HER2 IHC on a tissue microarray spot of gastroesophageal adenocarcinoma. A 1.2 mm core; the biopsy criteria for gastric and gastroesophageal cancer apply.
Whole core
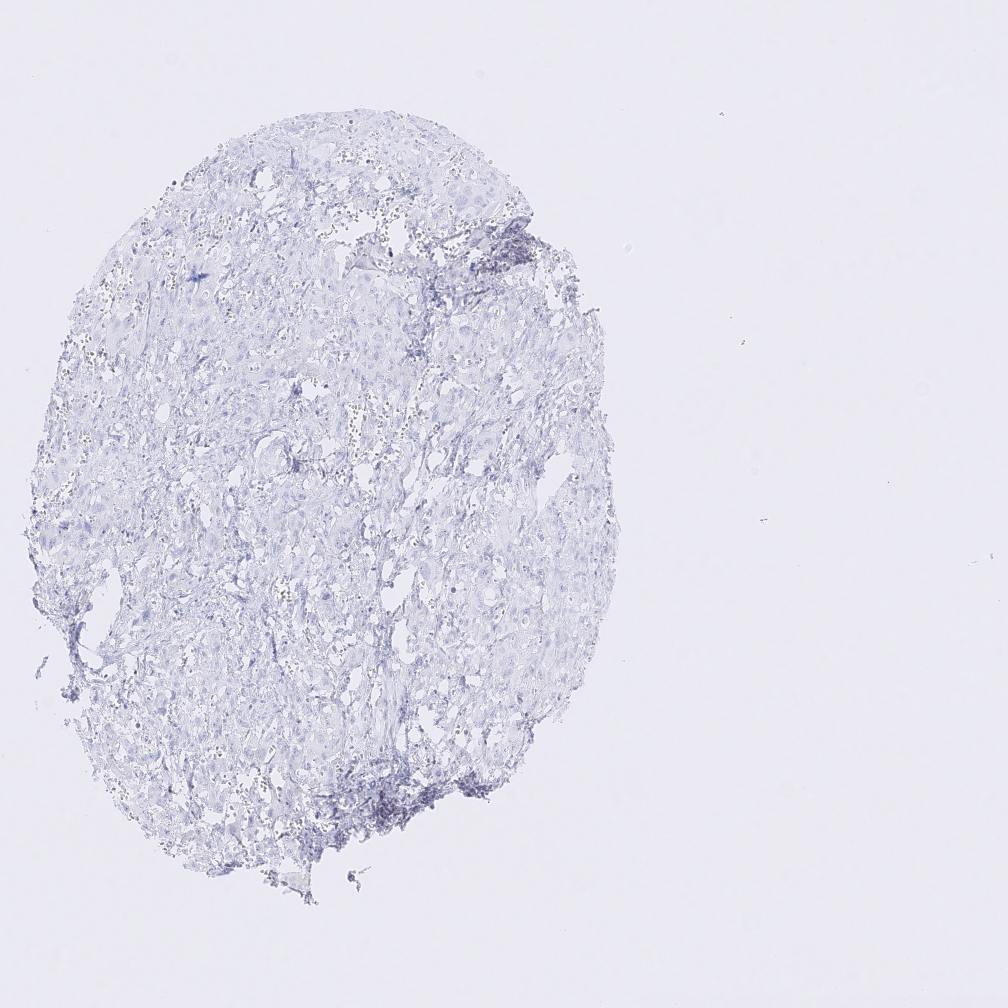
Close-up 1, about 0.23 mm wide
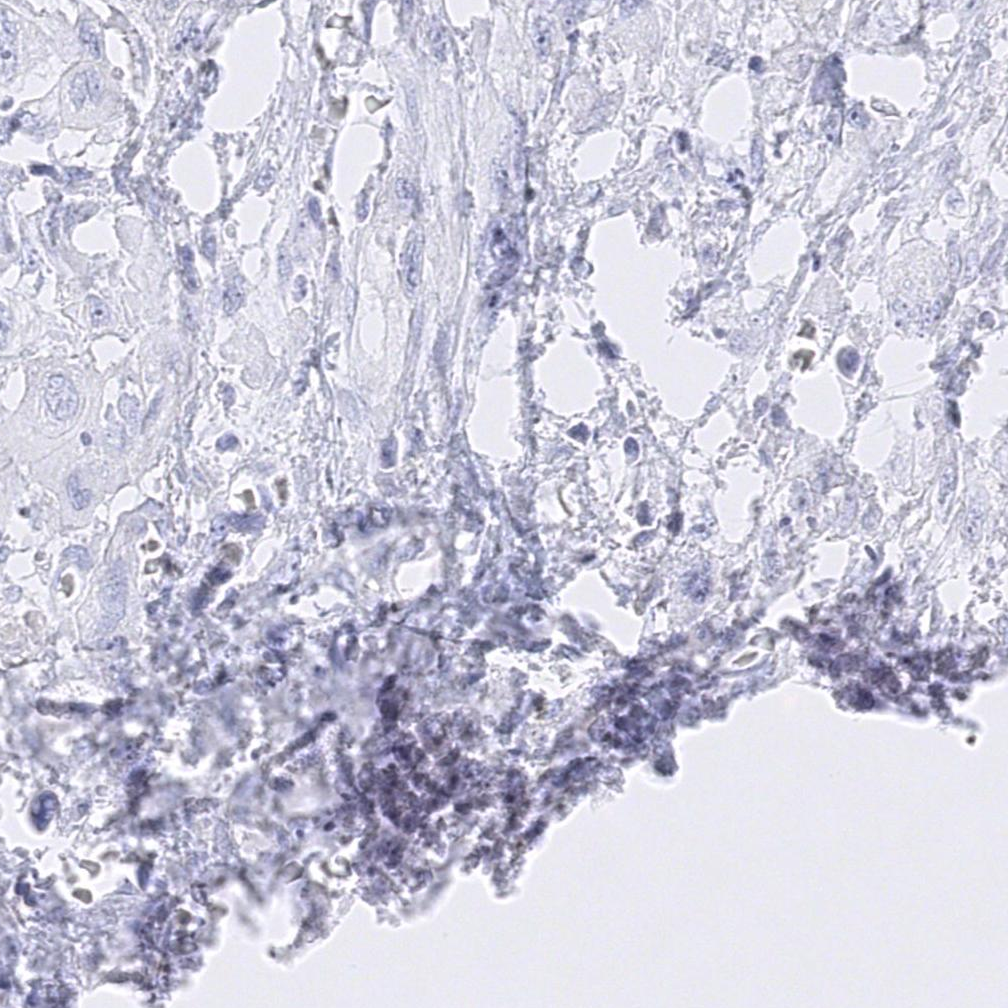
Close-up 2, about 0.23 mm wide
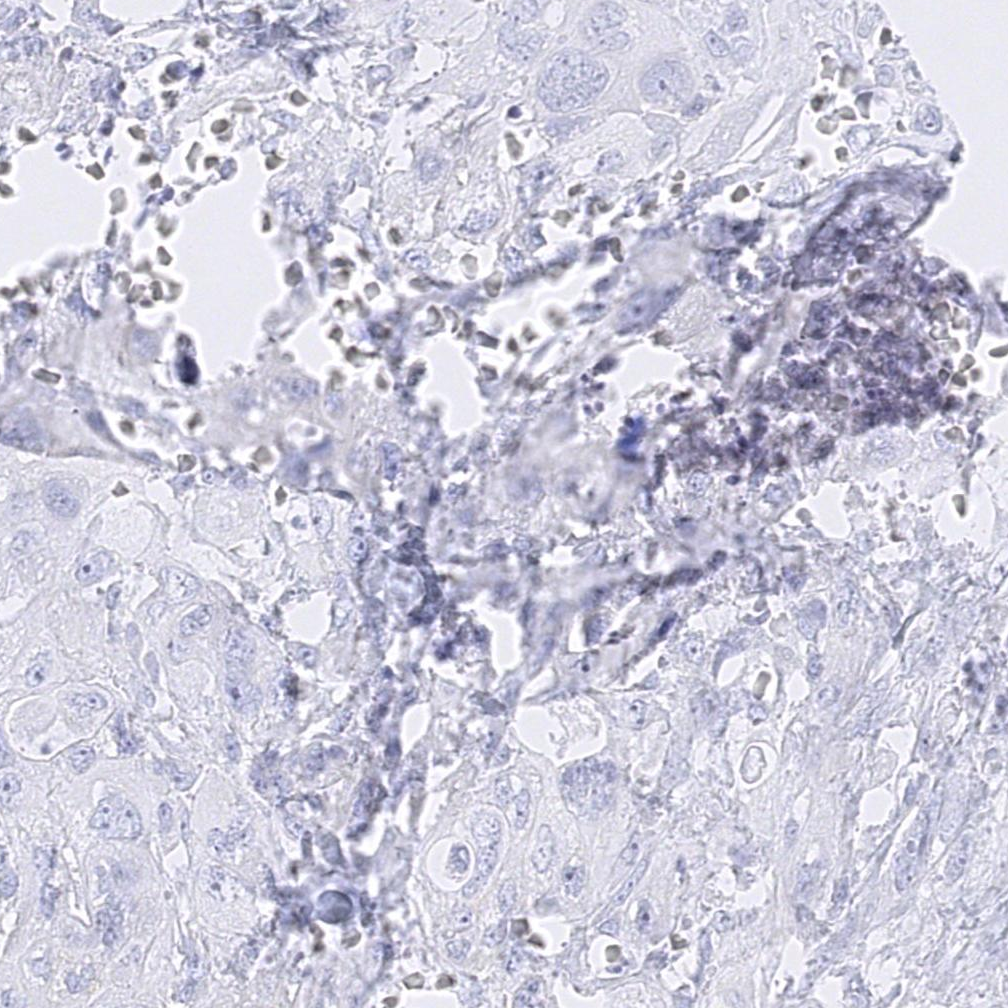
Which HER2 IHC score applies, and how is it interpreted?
Negative for HER2 by immunohistochemistry (score 0).